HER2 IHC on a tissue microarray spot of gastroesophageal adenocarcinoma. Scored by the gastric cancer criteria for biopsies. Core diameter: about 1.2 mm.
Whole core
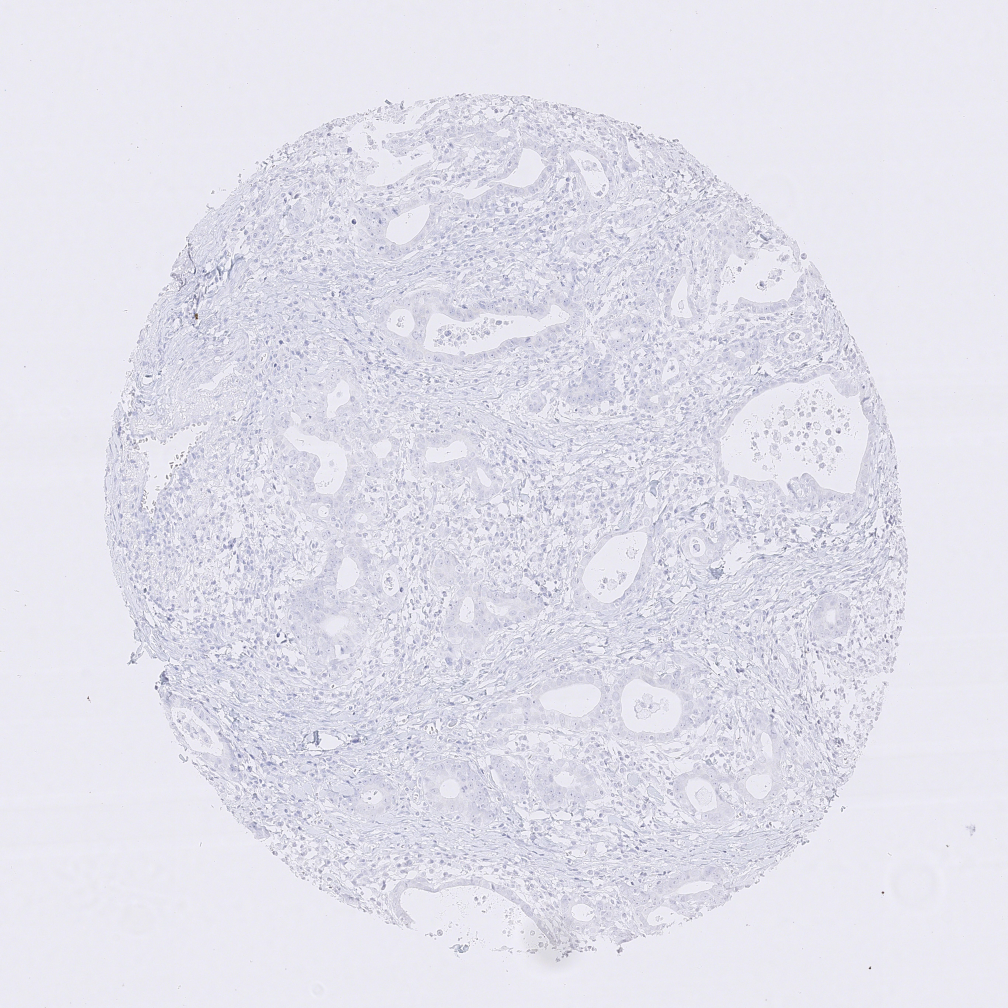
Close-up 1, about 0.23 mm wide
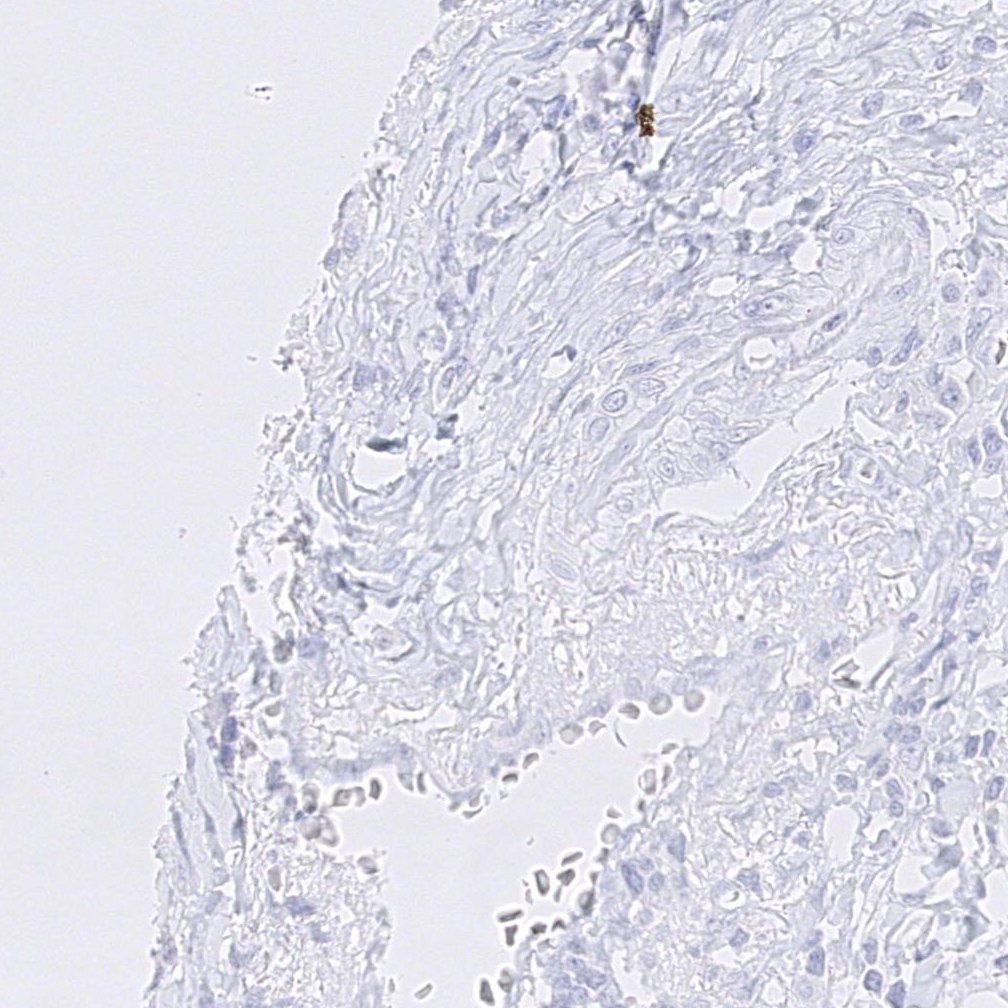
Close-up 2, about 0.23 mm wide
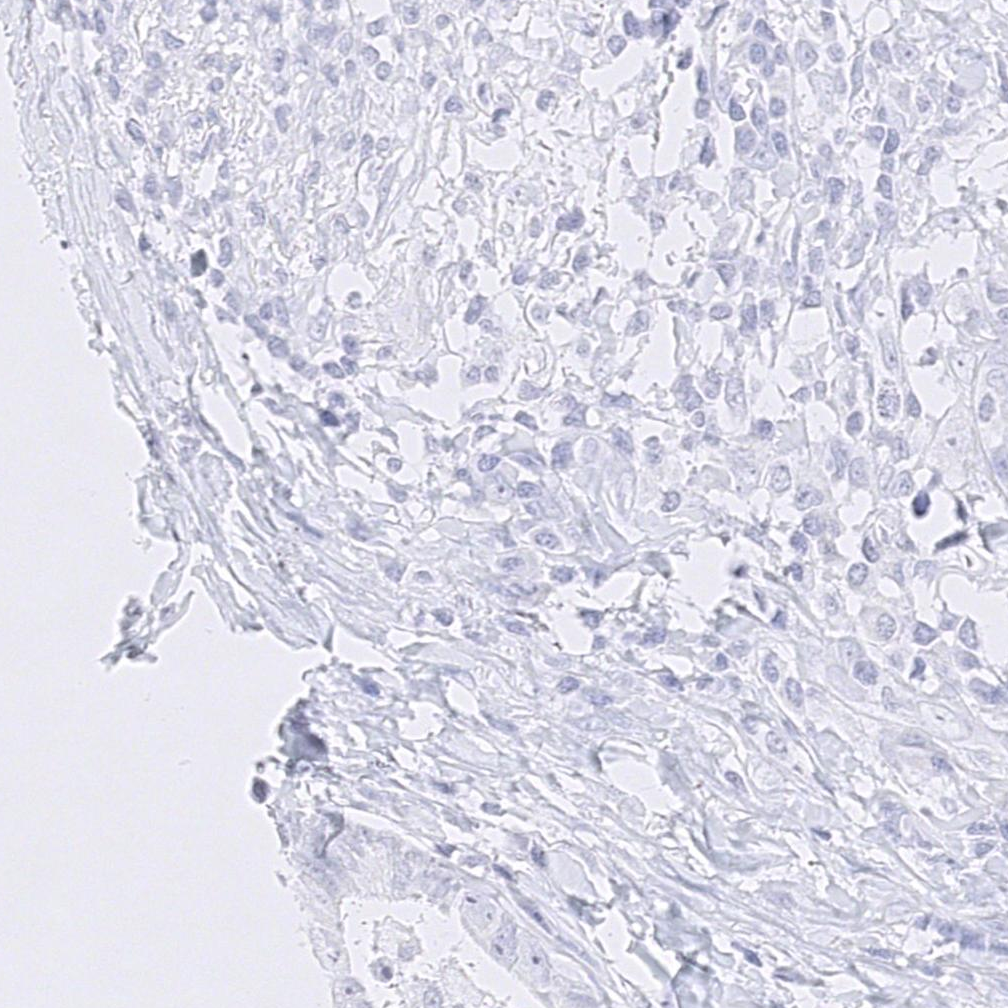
IHC score 0, negative.